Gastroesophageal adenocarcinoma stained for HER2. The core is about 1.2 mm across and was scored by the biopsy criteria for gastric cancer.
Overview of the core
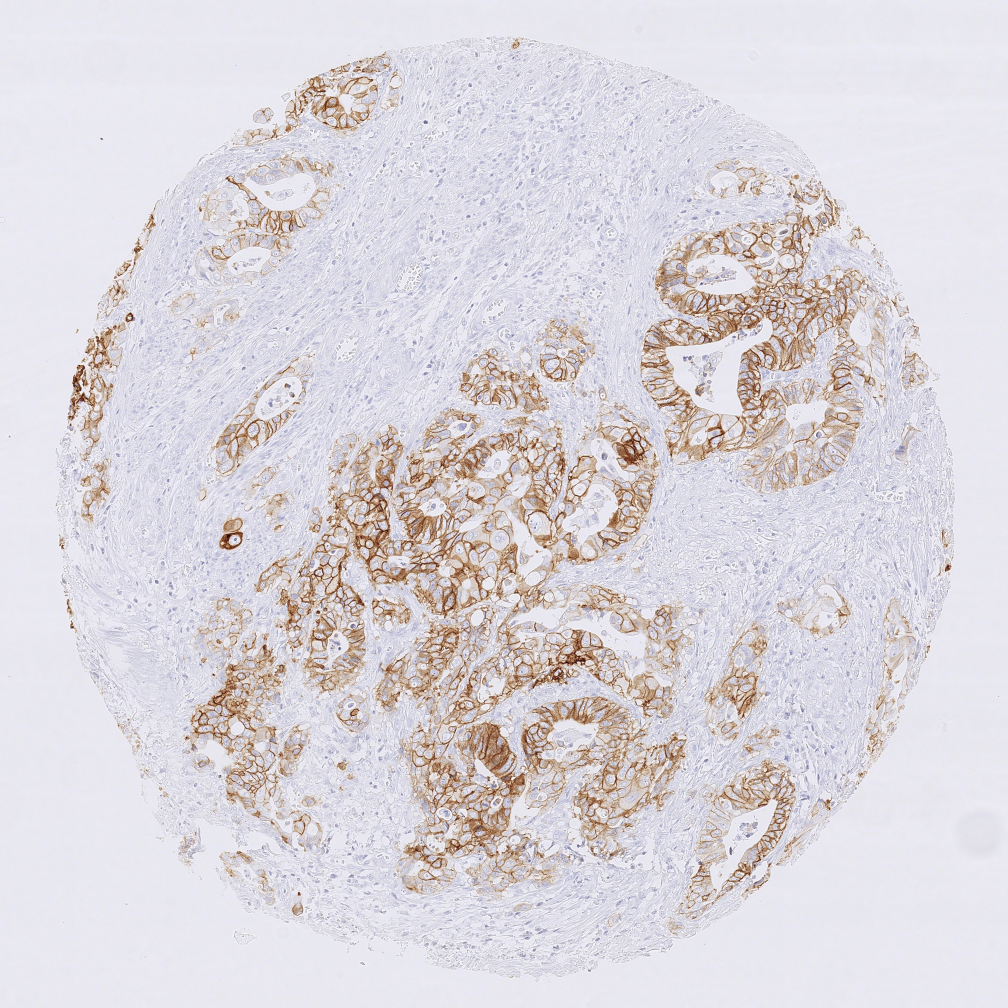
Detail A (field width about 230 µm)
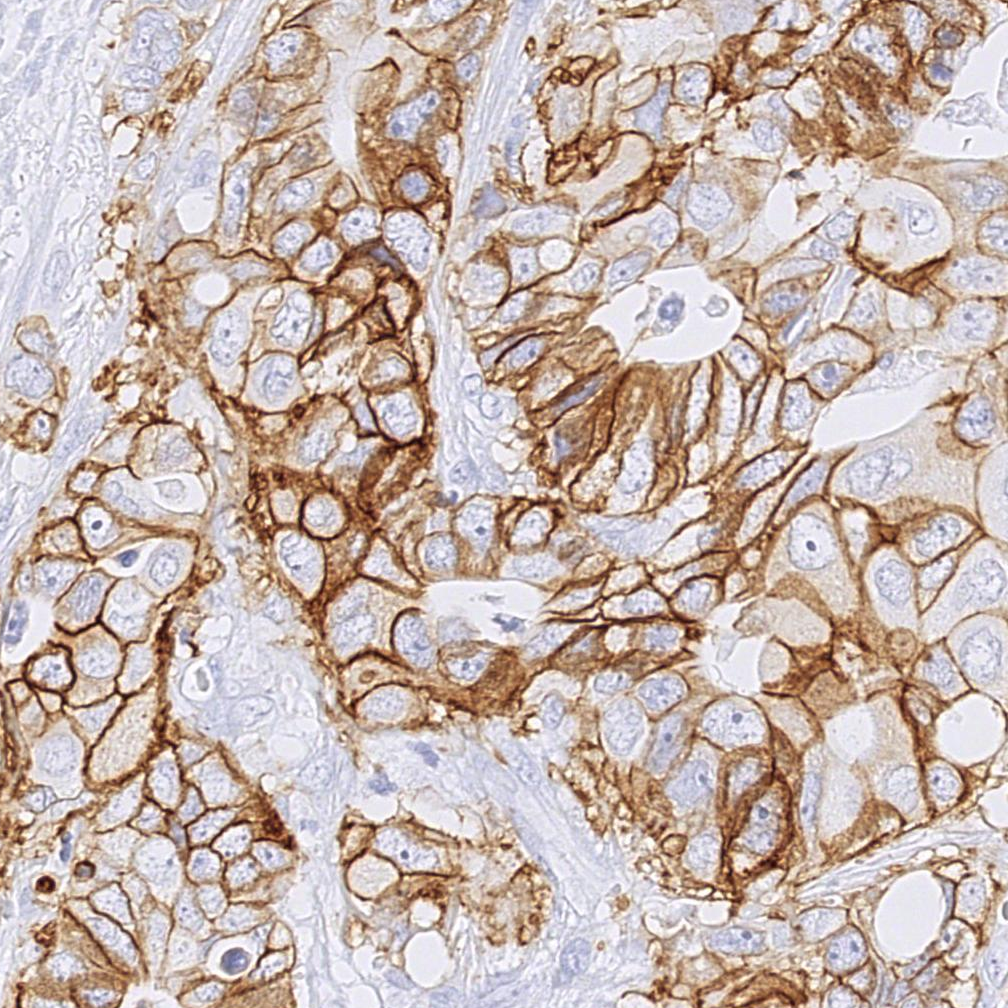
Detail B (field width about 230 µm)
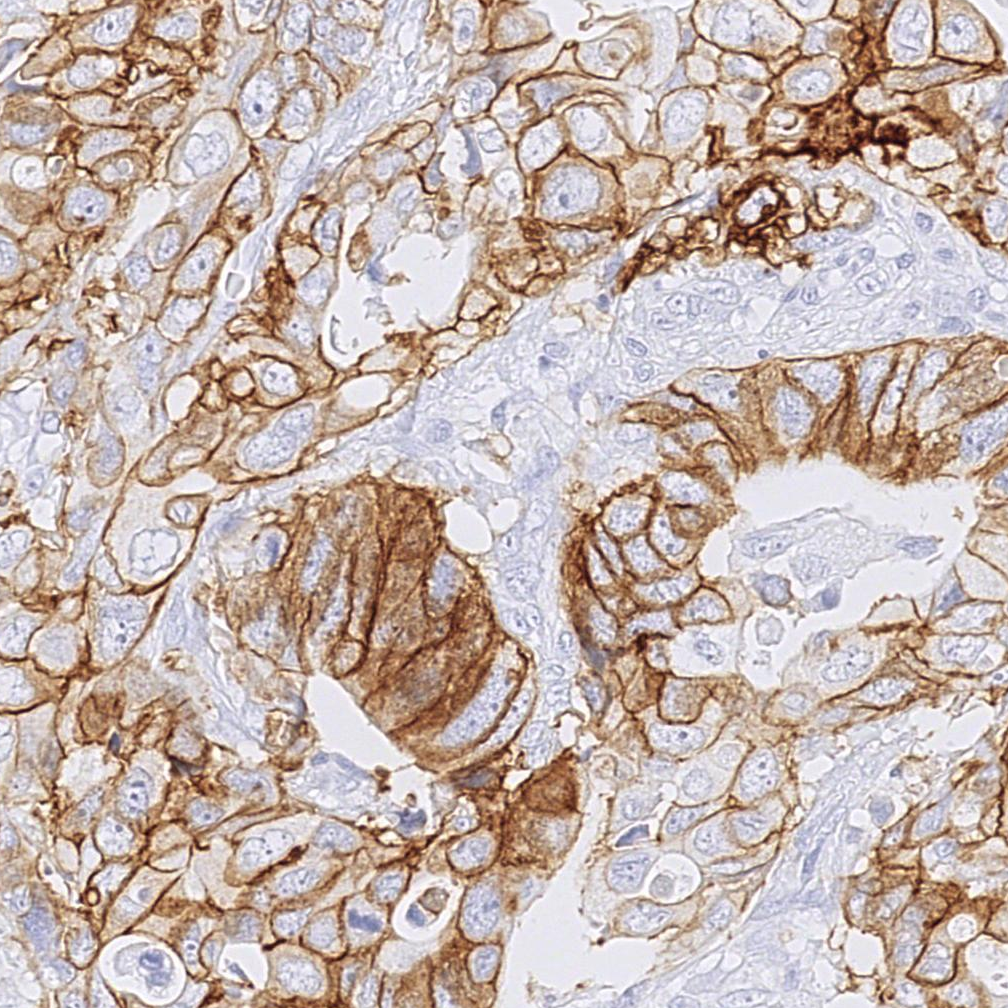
Score 3+, which is positive.